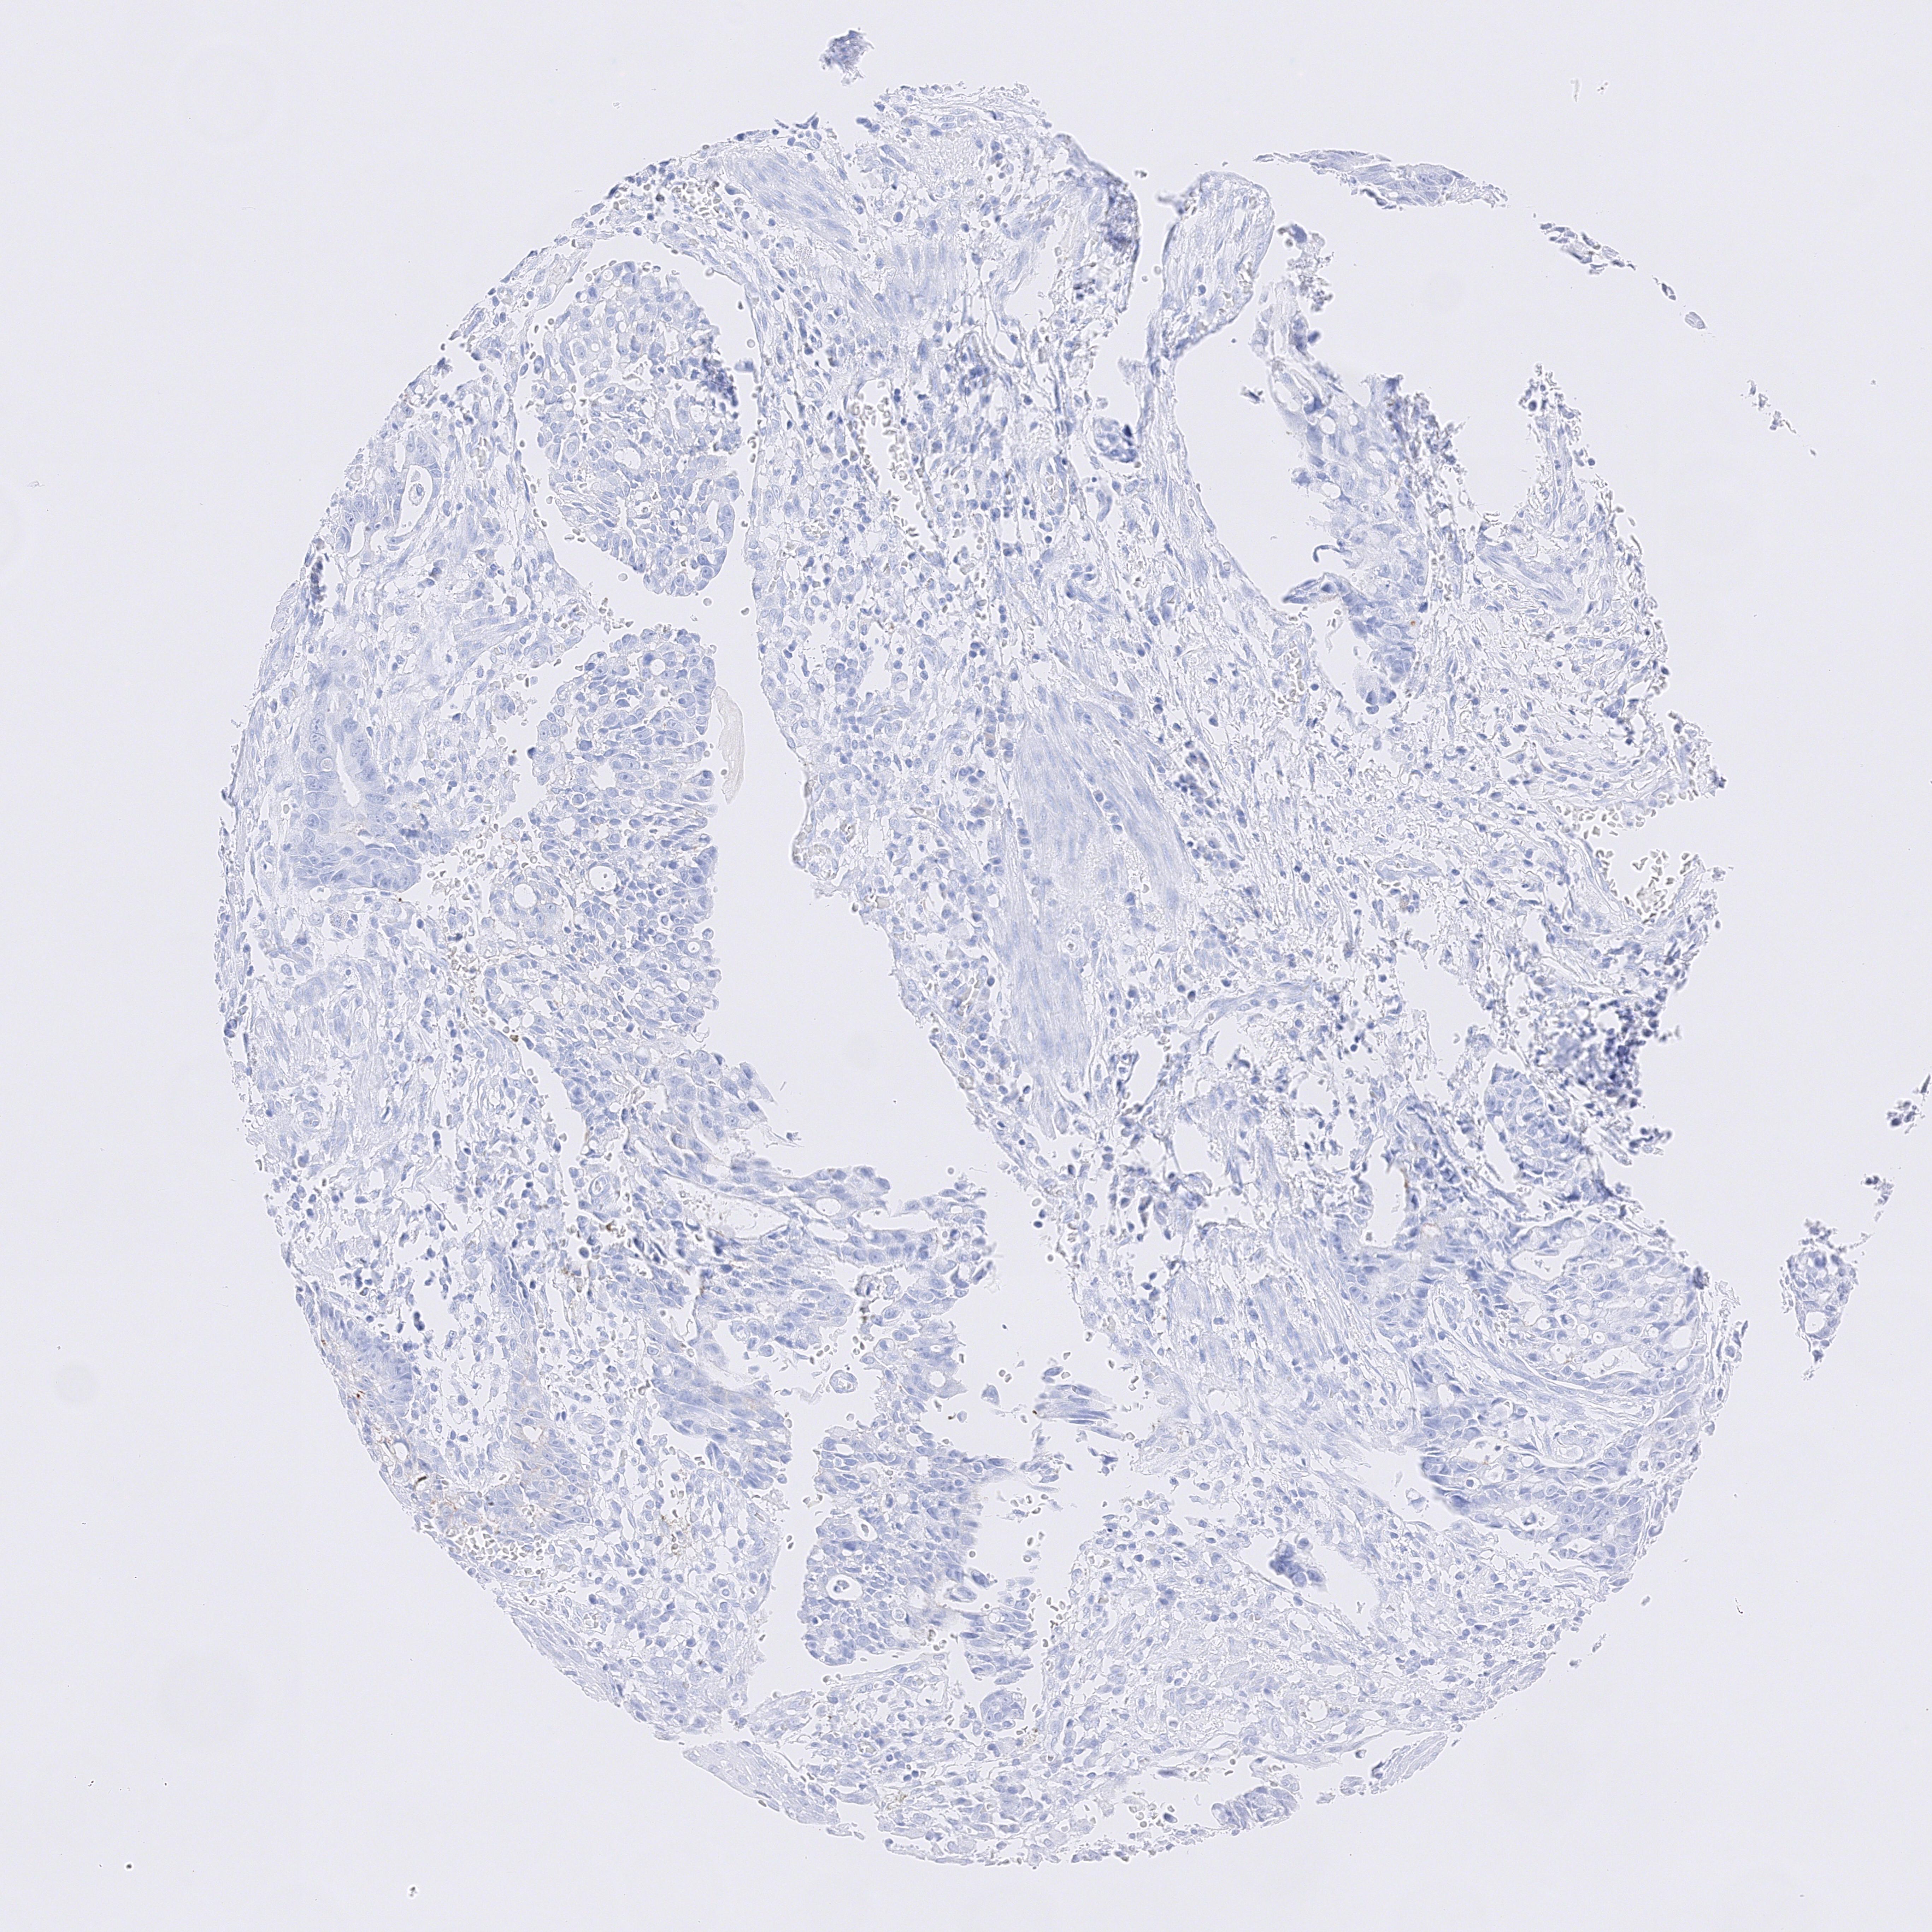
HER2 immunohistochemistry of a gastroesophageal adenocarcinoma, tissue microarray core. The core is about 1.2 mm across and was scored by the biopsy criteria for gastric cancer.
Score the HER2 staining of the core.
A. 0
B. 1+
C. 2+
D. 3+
A. 0